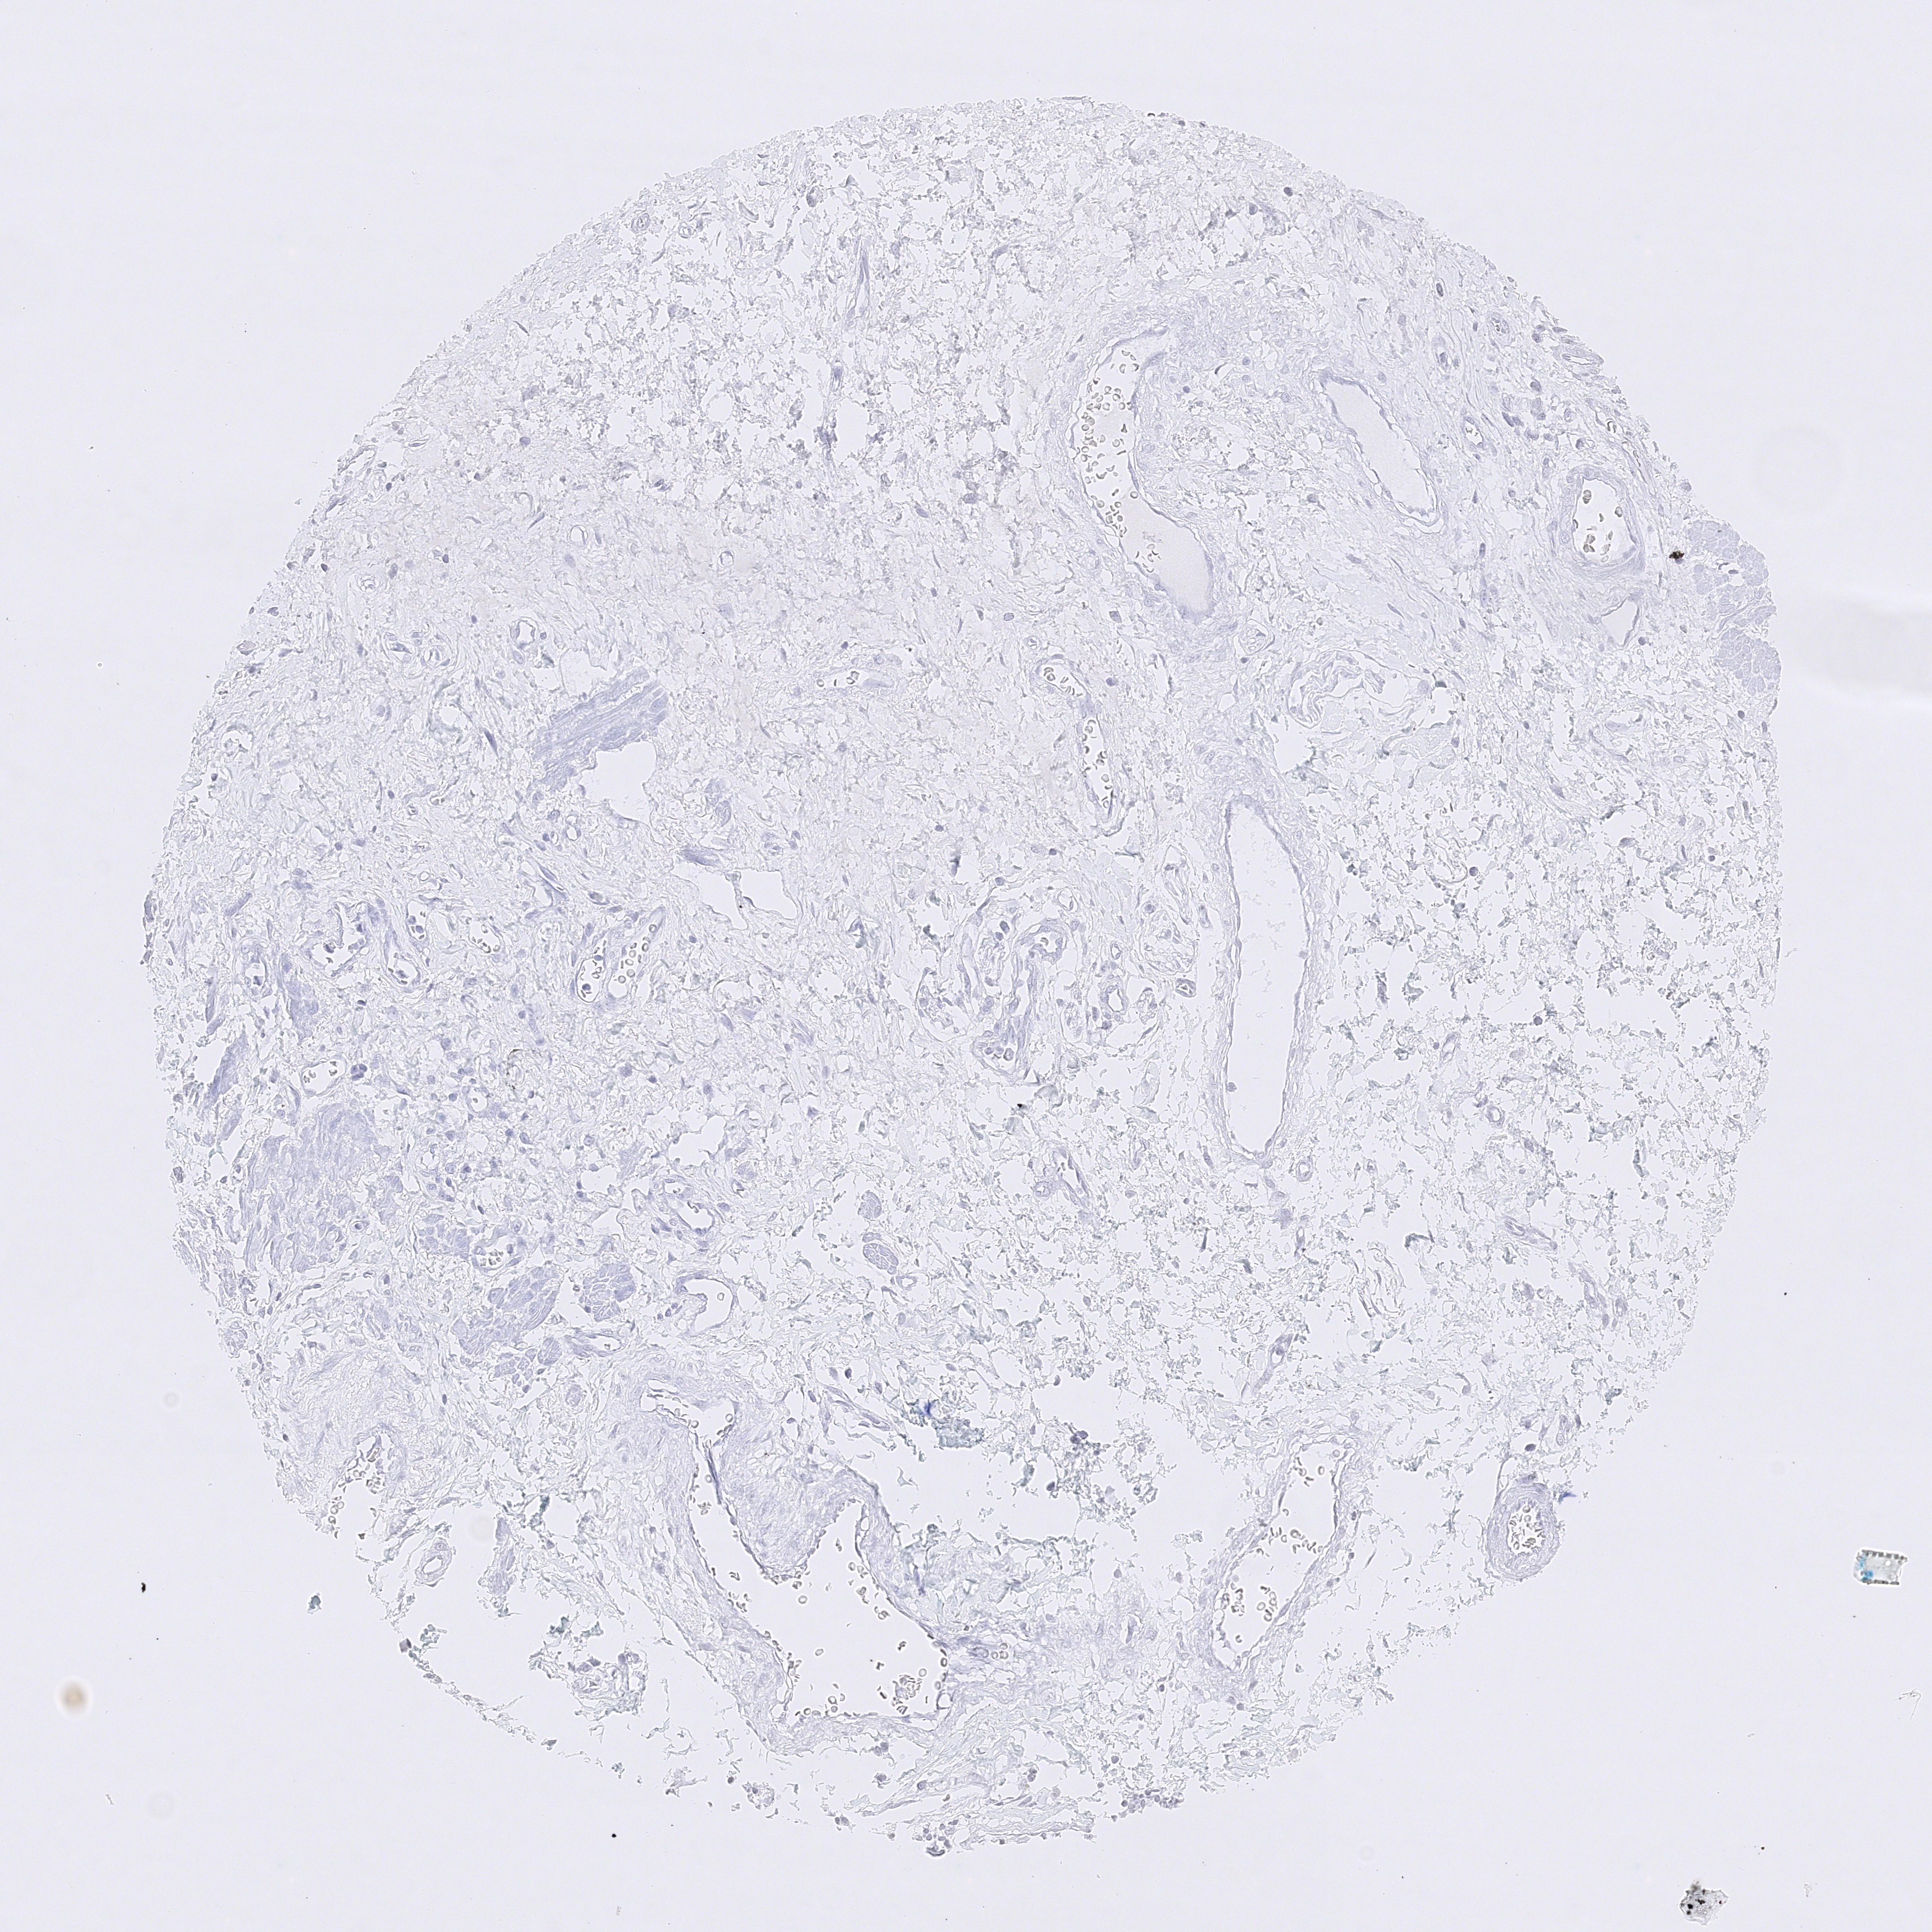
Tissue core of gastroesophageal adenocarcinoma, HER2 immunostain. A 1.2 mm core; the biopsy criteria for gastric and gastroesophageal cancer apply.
Negative for HER2 by immunohistochemistry (score 0).